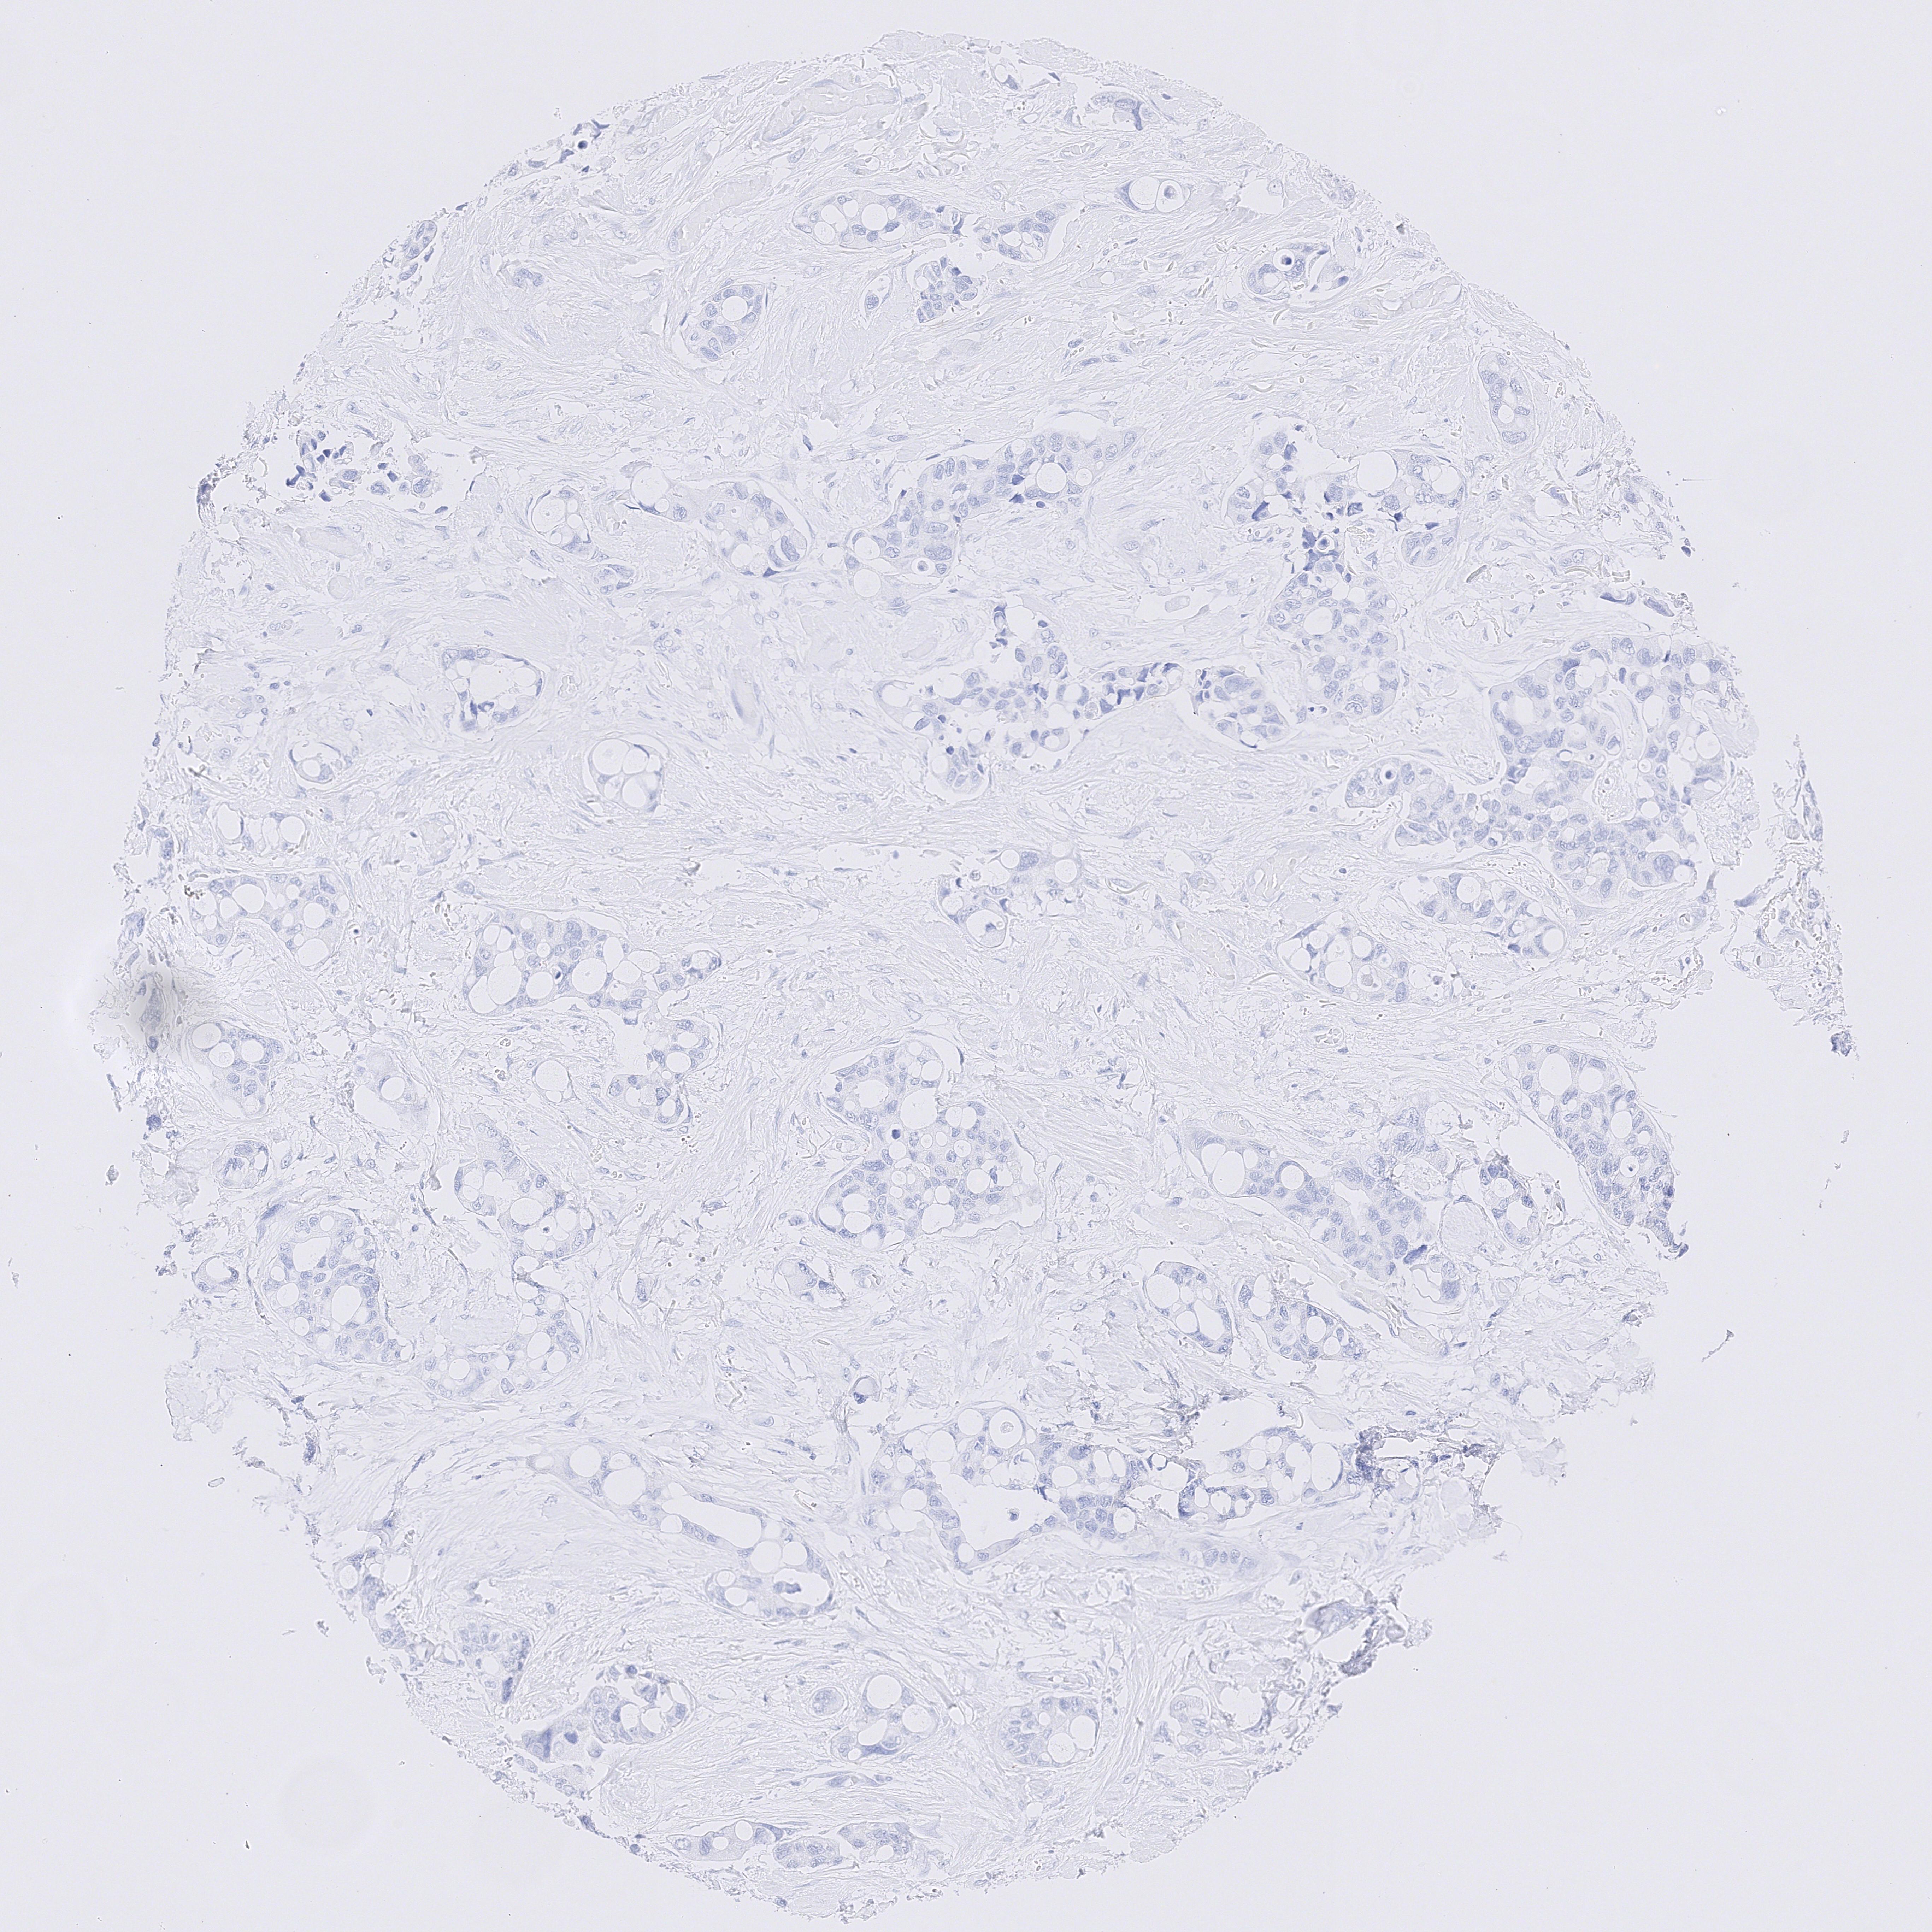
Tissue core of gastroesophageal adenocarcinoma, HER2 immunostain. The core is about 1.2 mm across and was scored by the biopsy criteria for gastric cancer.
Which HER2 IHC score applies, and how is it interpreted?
HER2 IHC score 0, defined as no group of 5 or more tumor cells with membrane staining. The result is negative.